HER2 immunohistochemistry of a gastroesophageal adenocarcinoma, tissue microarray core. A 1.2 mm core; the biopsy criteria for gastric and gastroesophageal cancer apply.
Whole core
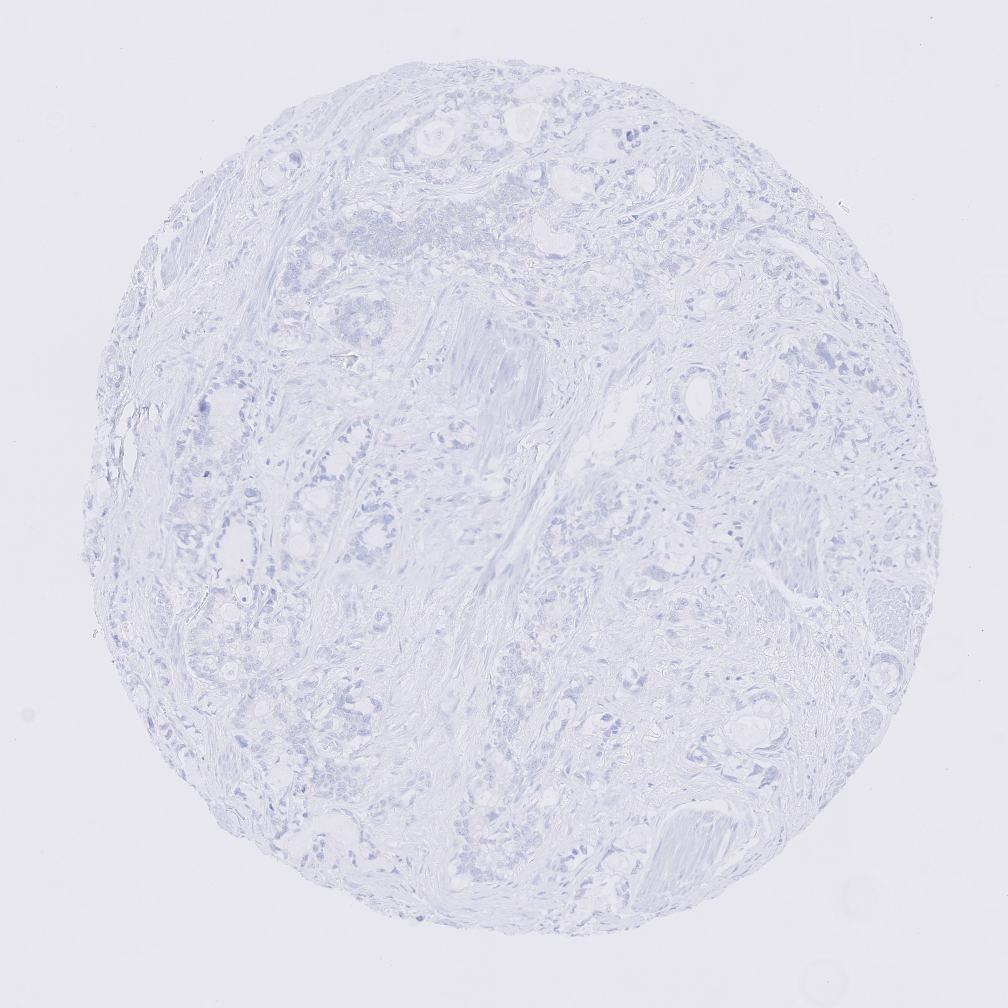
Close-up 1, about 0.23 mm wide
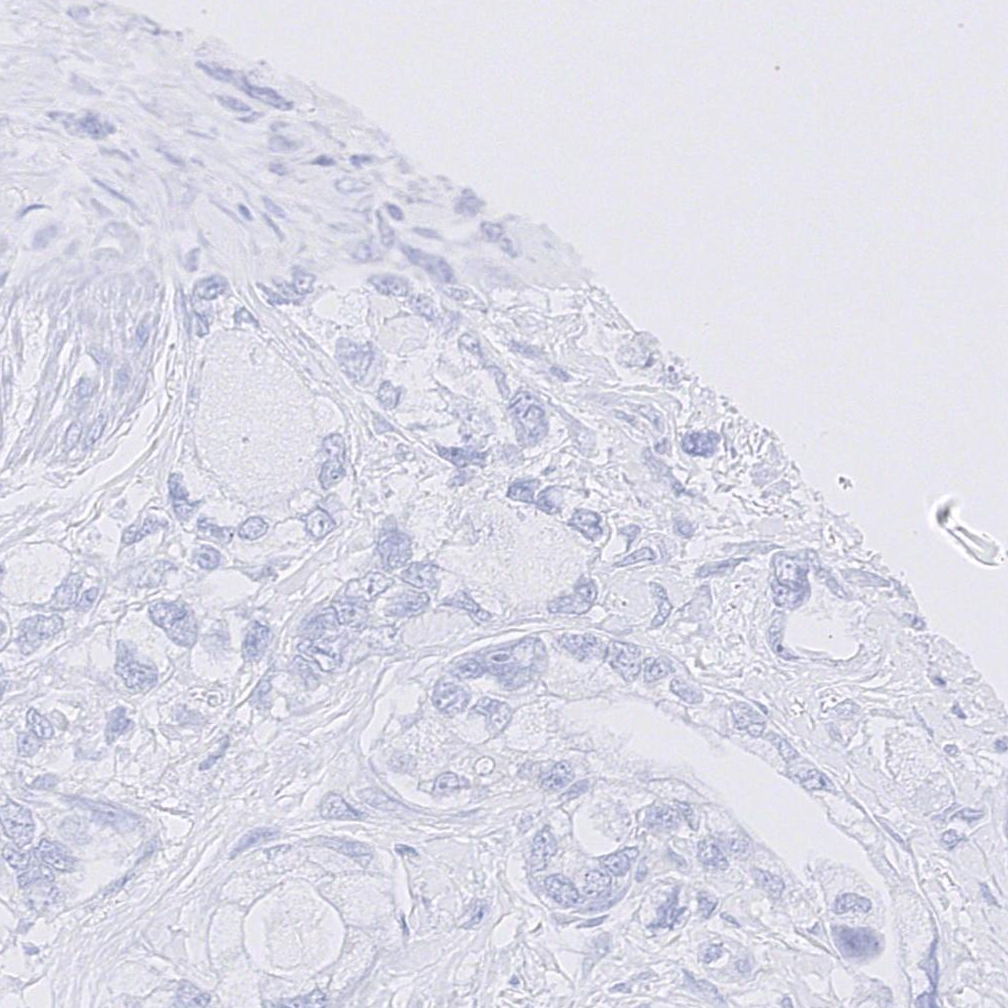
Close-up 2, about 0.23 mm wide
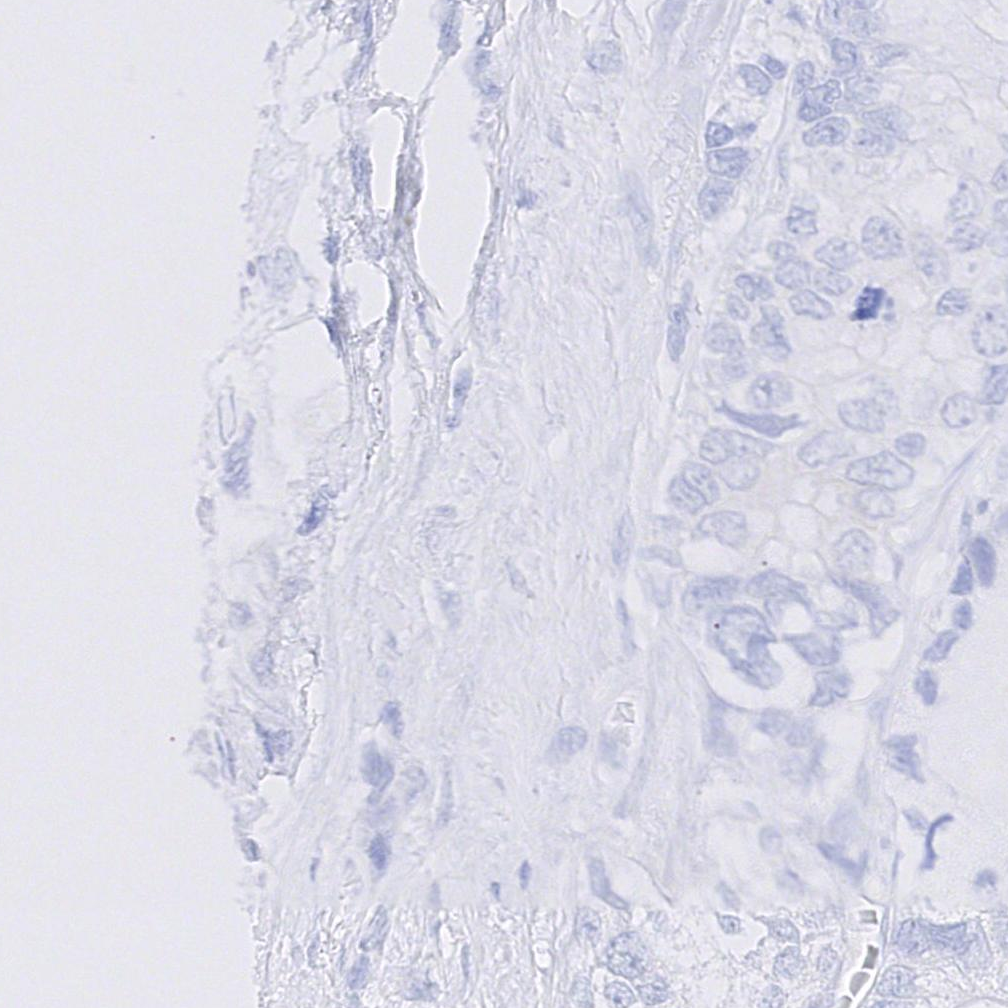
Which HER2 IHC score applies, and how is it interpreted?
Score 0, which is negative.